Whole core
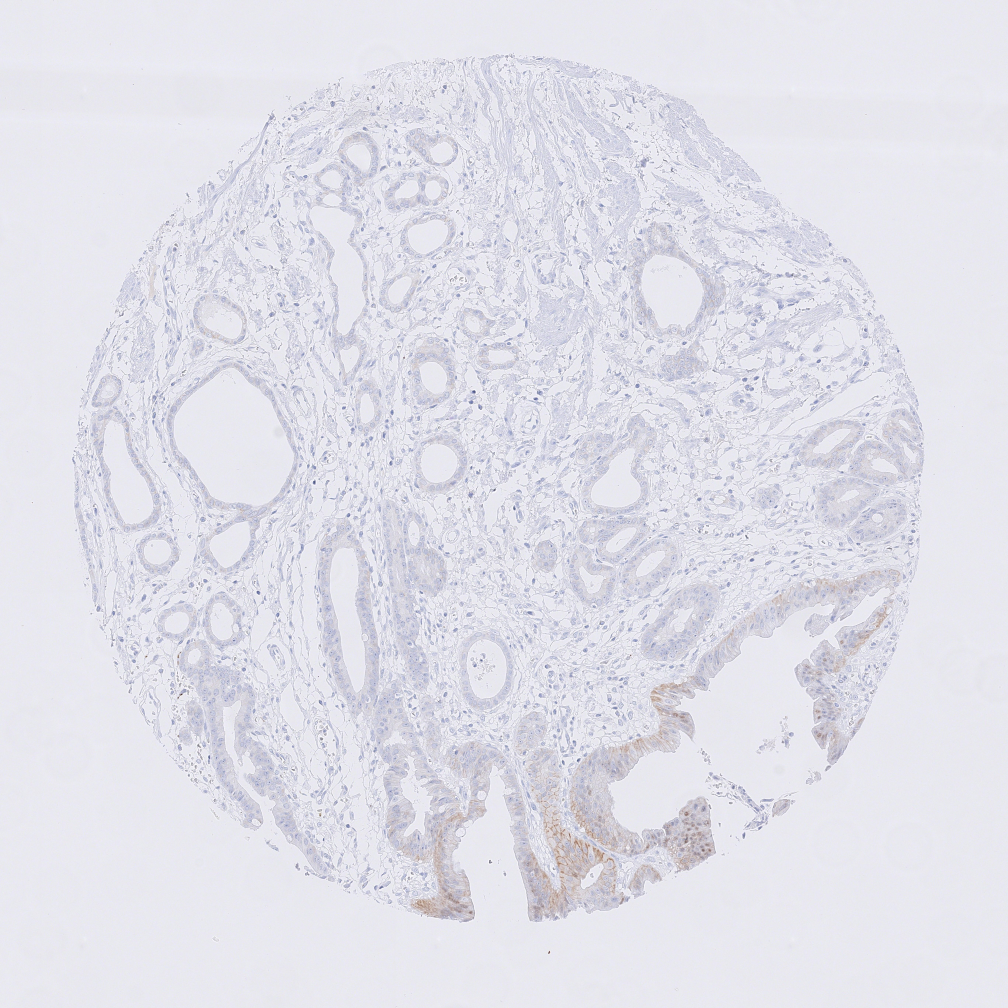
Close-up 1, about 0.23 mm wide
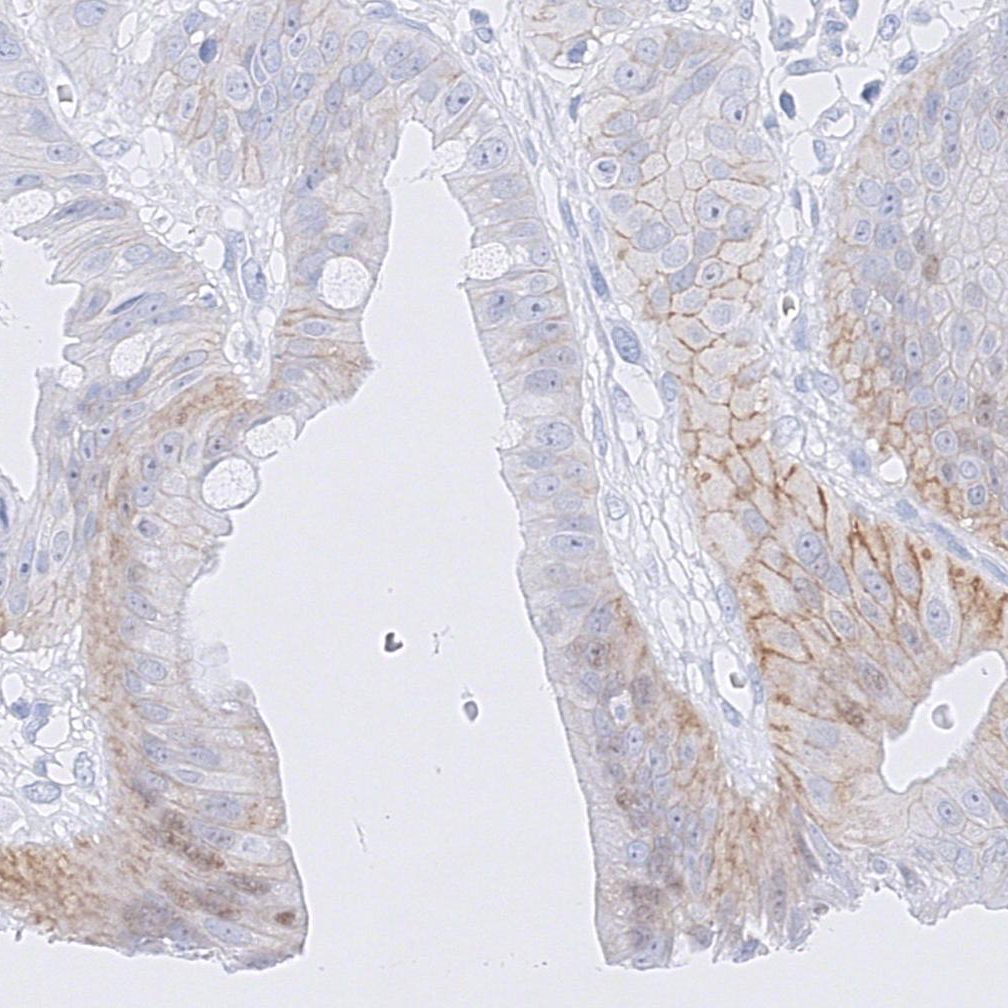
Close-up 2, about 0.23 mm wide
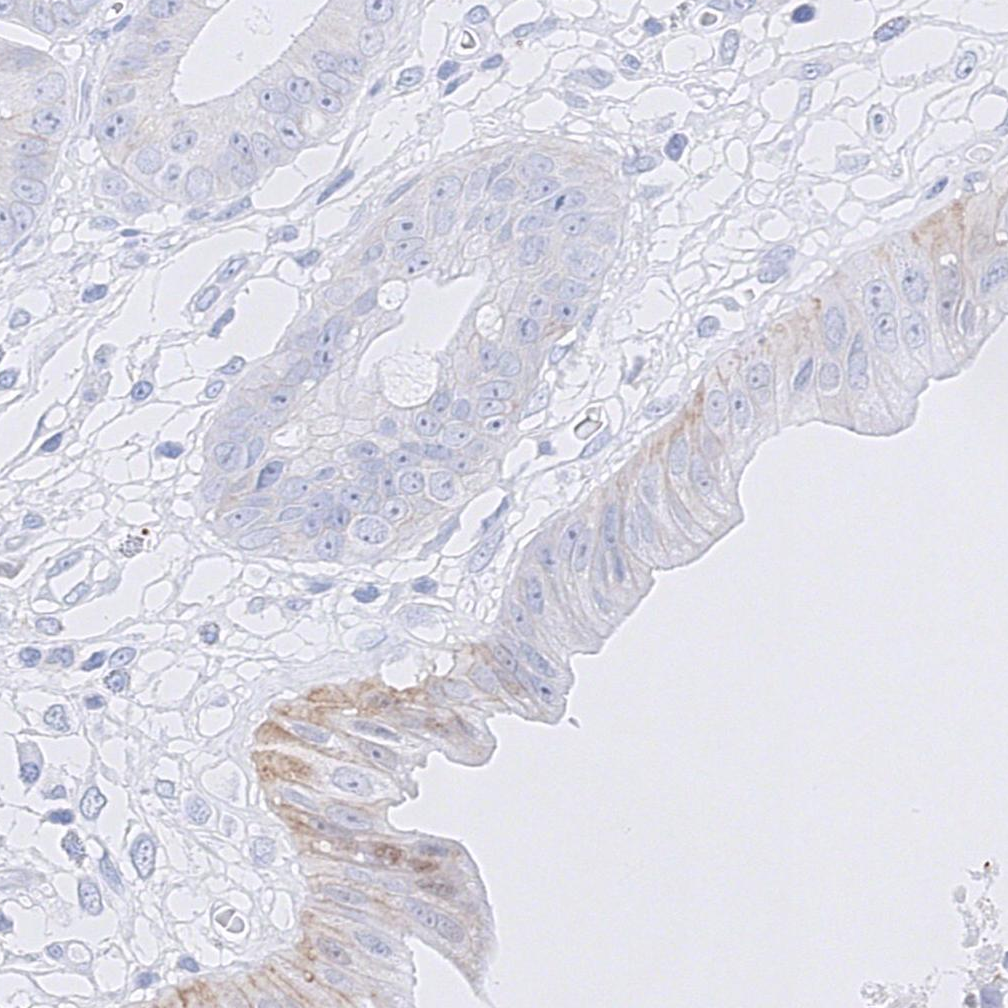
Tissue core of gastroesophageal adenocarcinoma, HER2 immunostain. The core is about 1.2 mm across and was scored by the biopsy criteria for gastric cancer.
HER2 status: negative